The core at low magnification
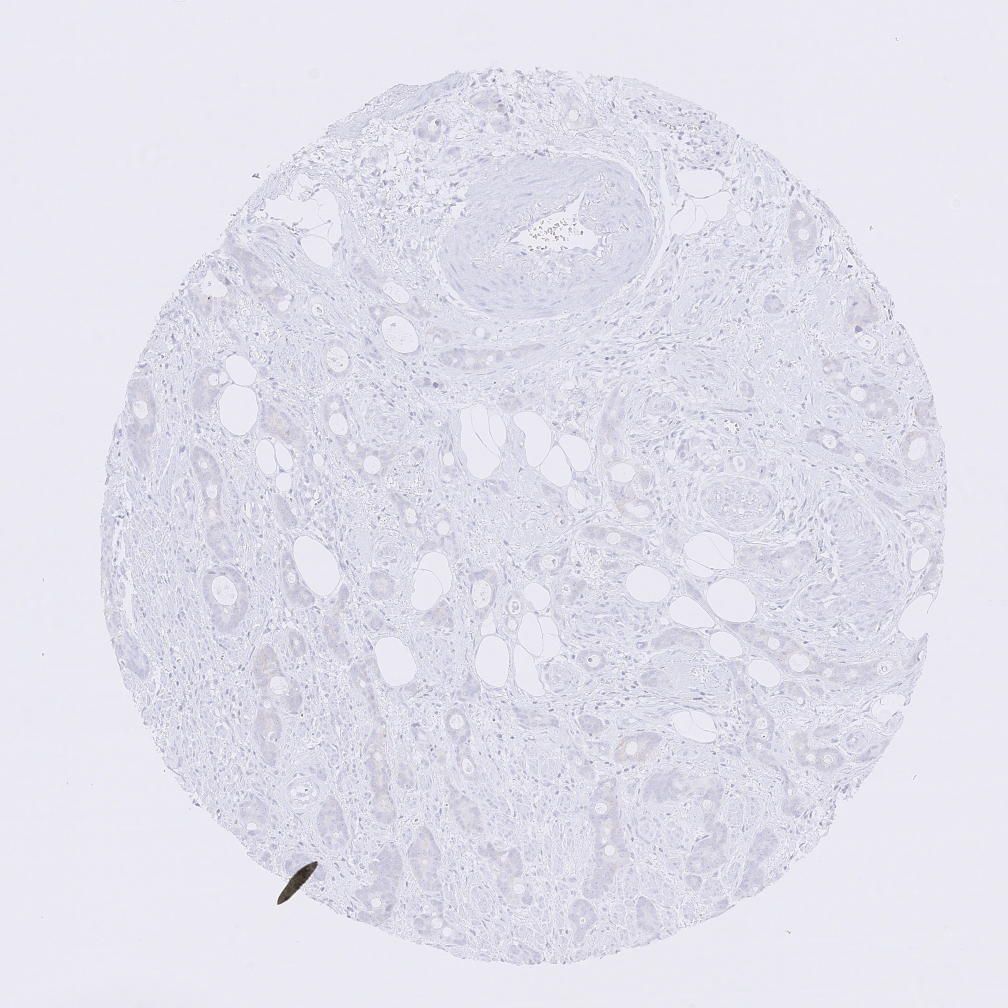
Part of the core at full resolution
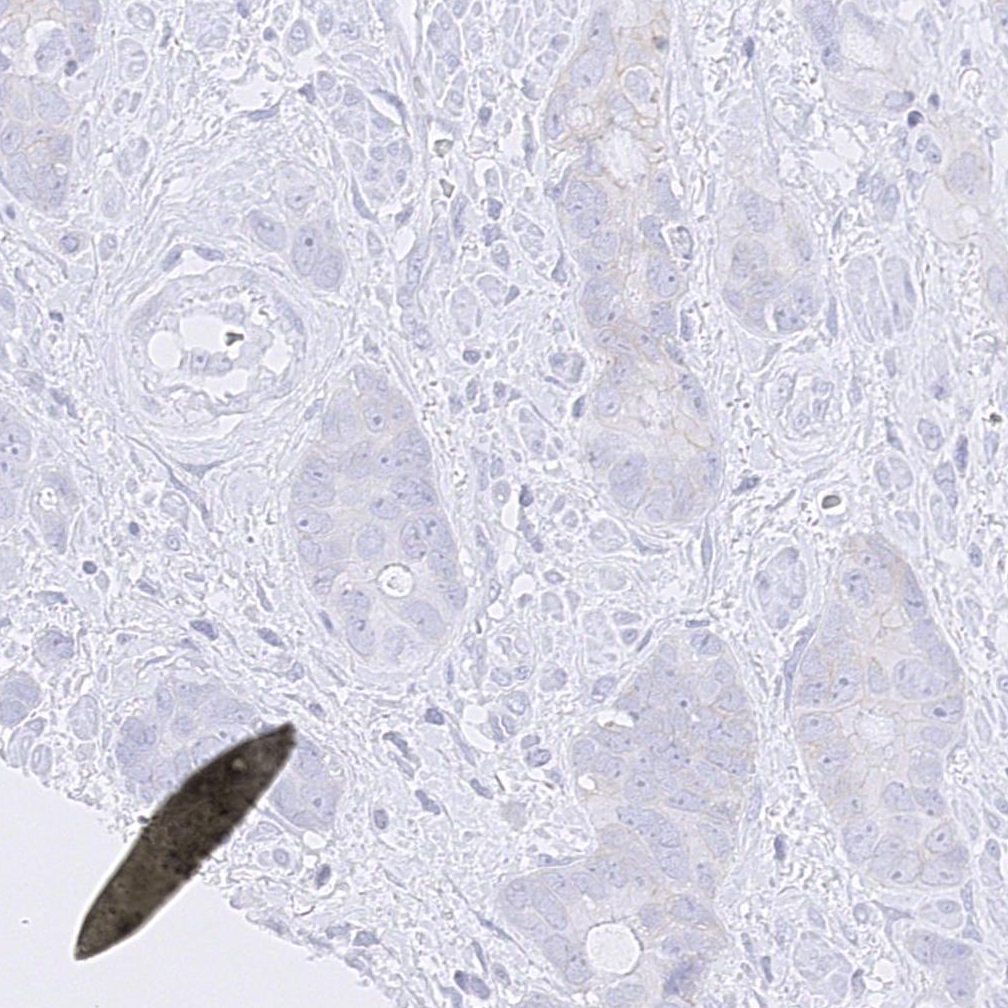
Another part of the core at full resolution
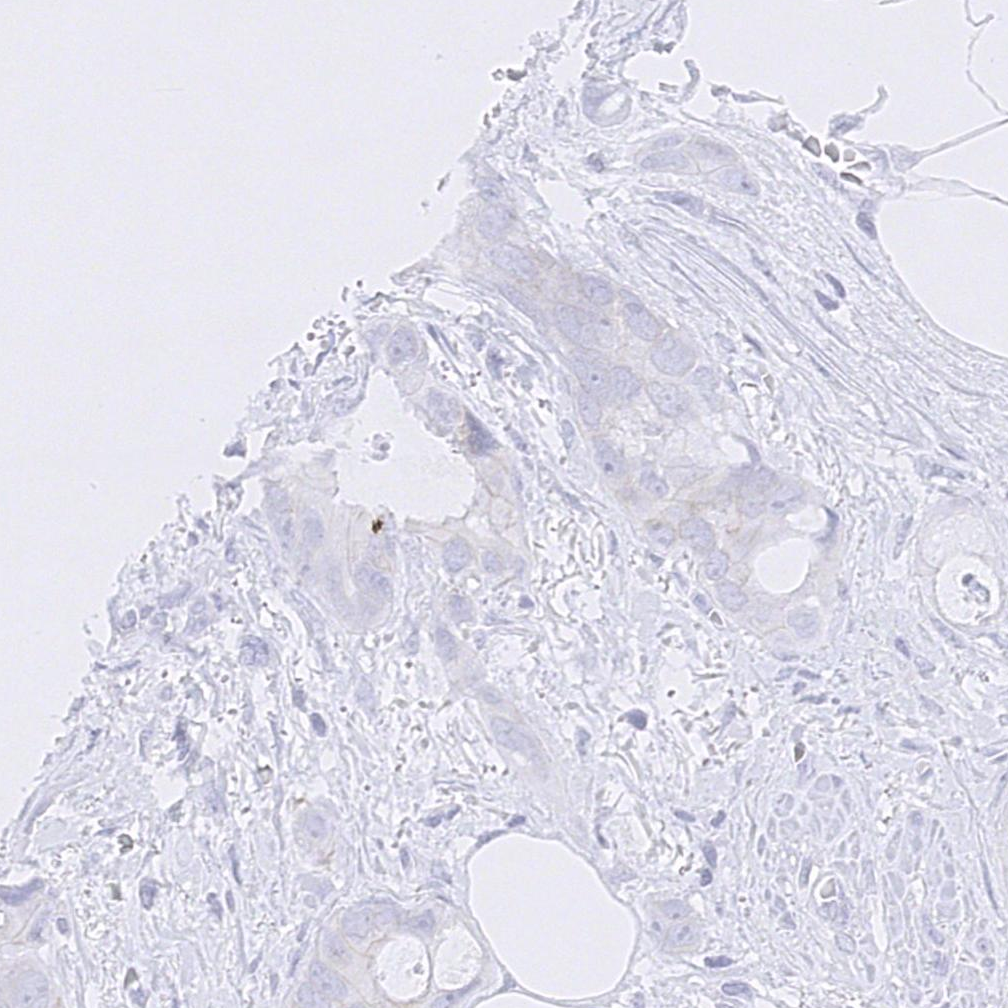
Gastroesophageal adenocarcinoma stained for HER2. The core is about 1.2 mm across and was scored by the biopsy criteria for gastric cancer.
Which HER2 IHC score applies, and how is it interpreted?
Score 0, which is negative.